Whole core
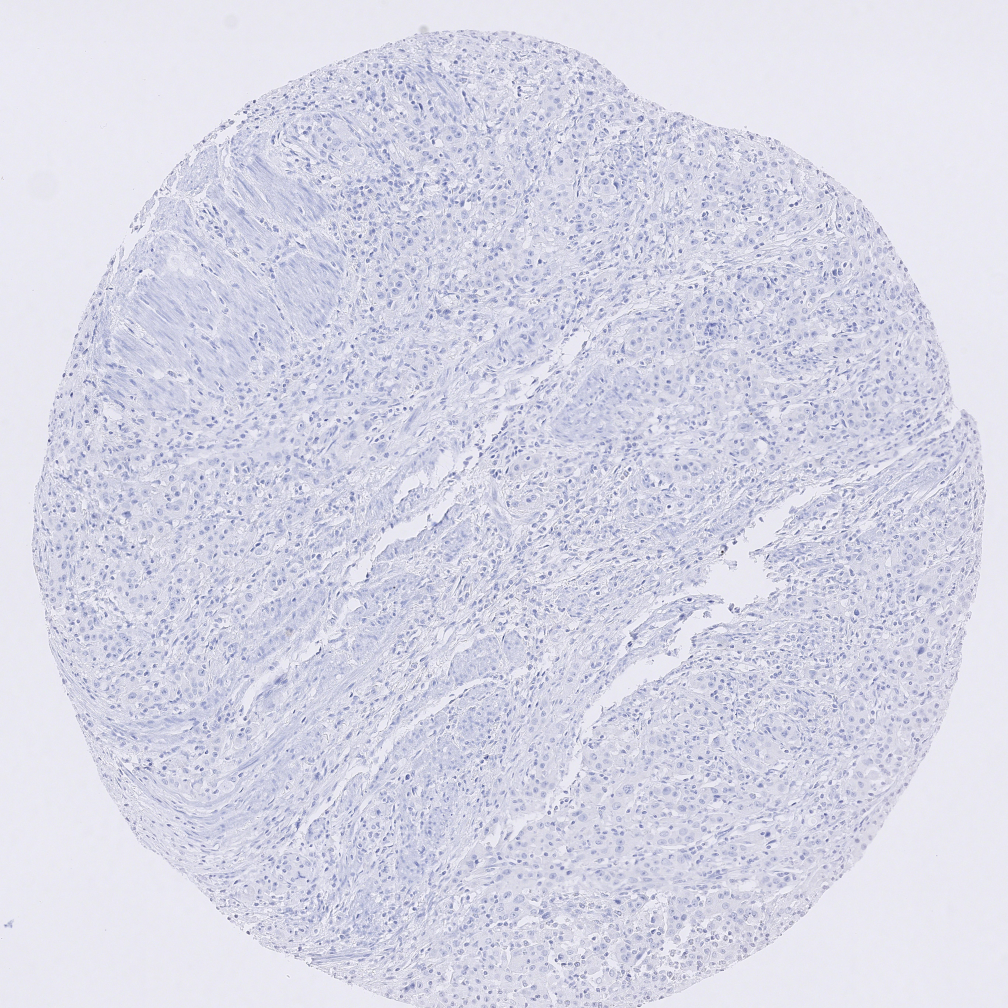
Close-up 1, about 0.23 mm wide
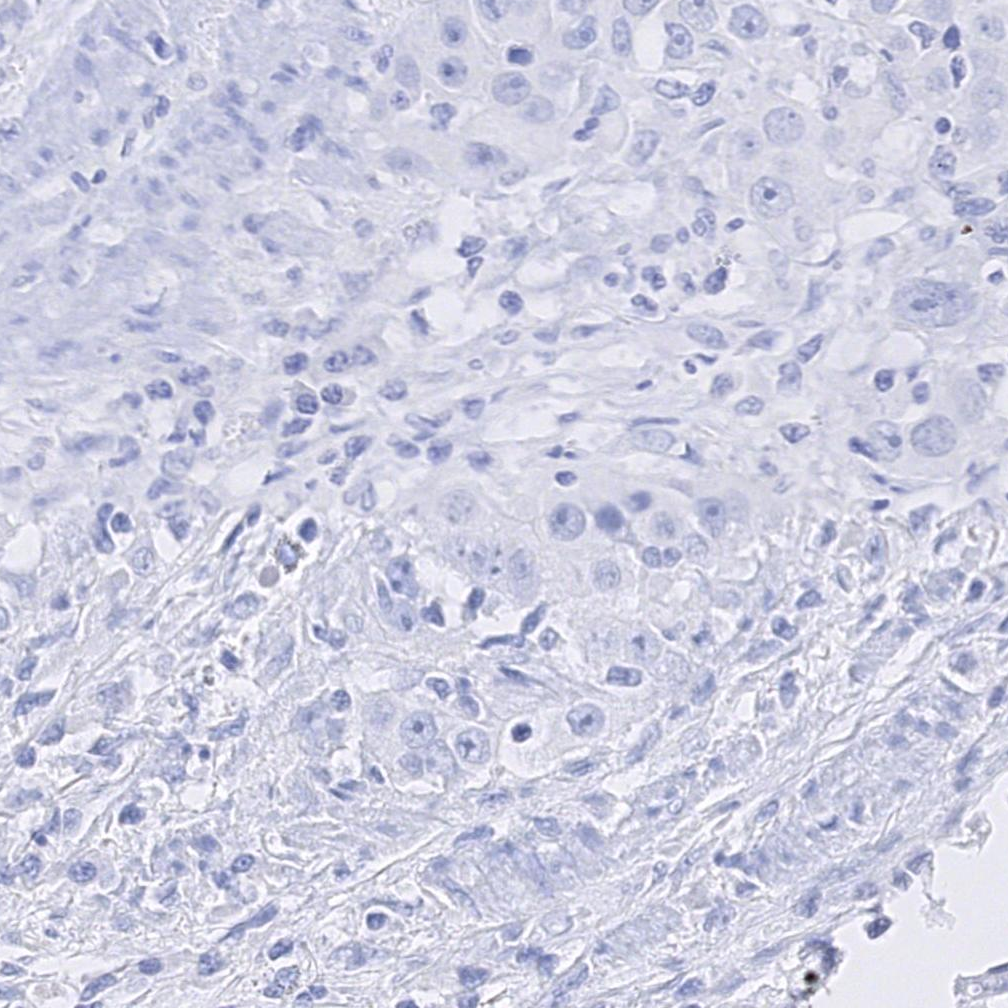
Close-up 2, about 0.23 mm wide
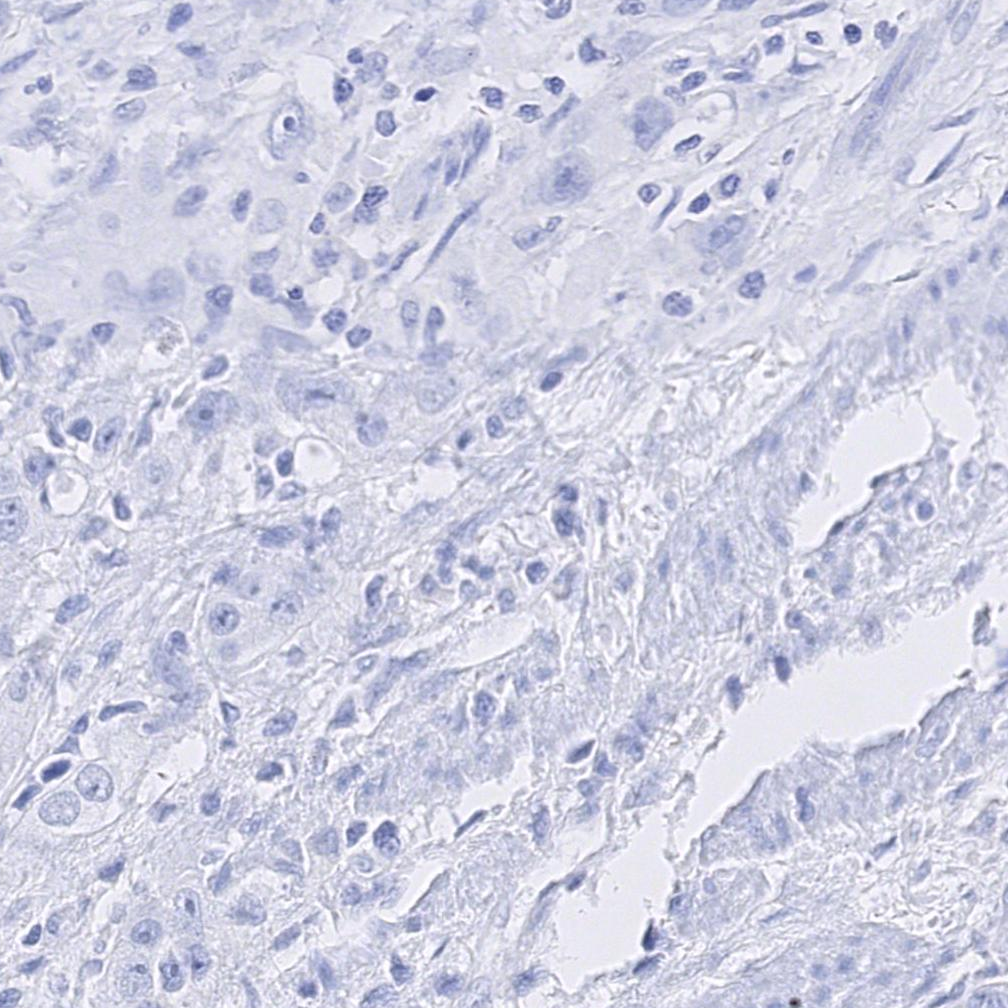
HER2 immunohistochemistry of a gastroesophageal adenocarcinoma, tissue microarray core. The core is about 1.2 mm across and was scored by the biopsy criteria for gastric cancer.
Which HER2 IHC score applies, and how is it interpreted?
HER2 IHC score: 0 (negative).